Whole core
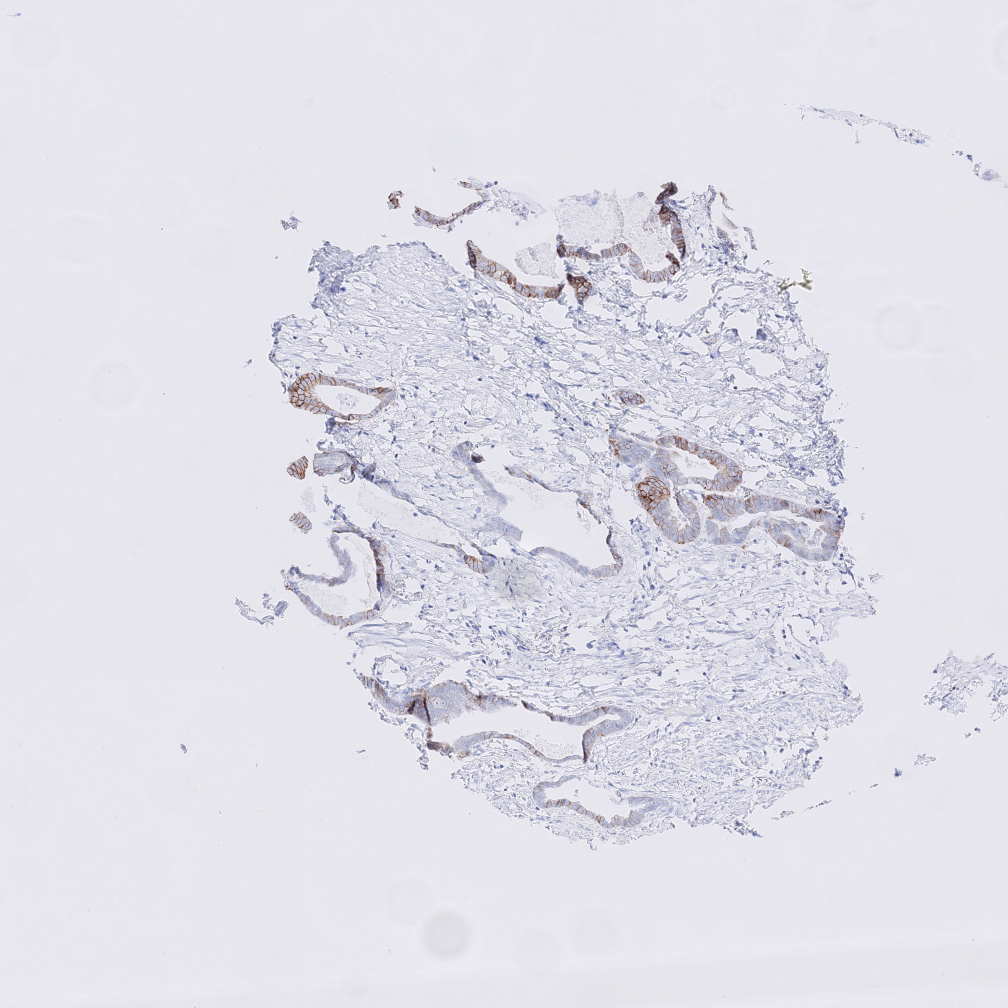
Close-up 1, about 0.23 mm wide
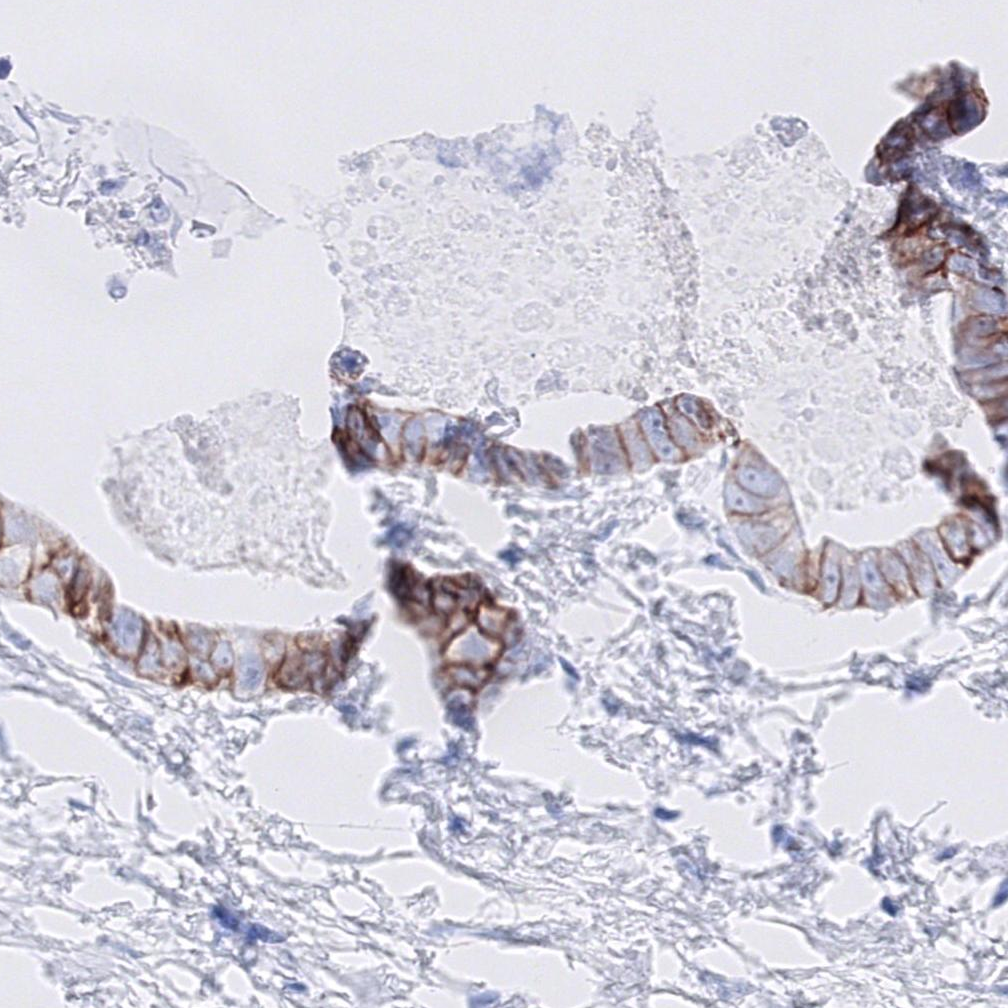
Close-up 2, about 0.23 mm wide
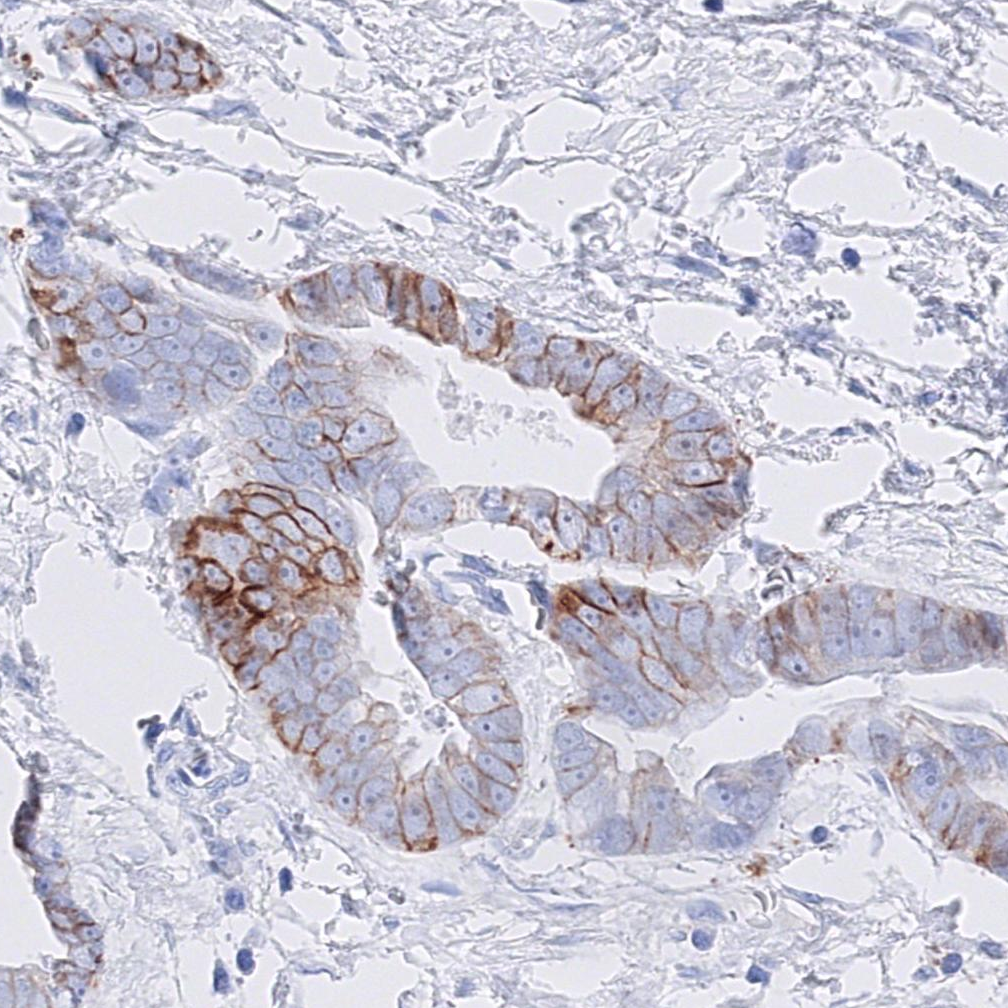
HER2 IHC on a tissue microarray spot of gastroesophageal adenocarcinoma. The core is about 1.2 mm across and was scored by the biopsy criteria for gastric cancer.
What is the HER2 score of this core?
HER2 IHC score 3+, defined as a cluster of 5 or more tumor cells with strong membrane staining, complete, basolateral or lateral. The result is positive.